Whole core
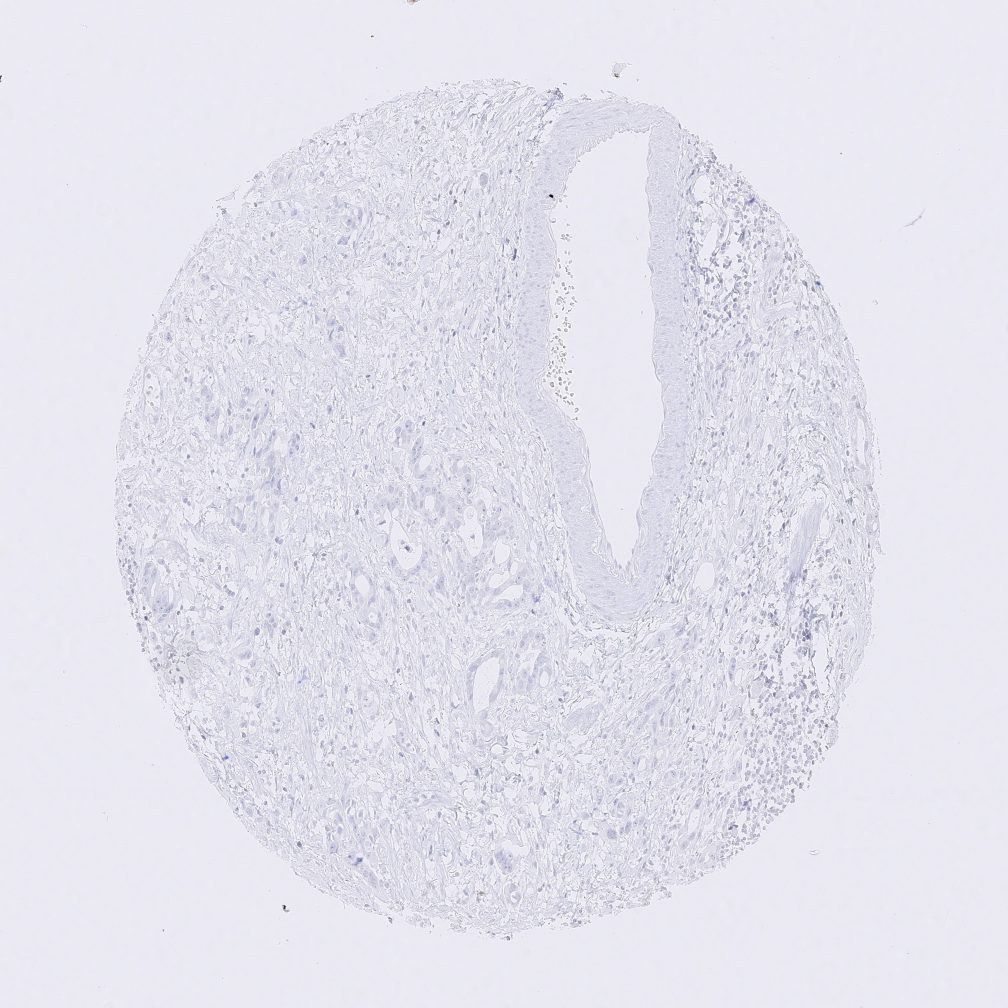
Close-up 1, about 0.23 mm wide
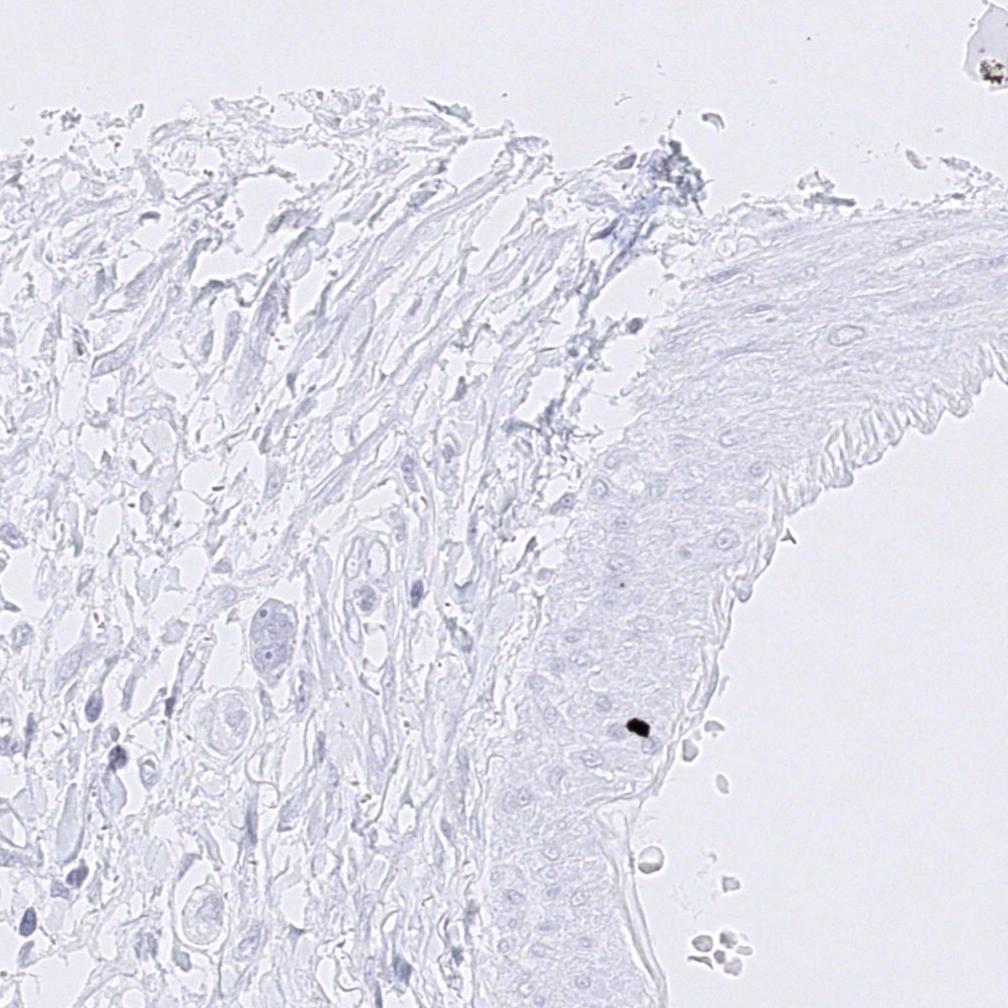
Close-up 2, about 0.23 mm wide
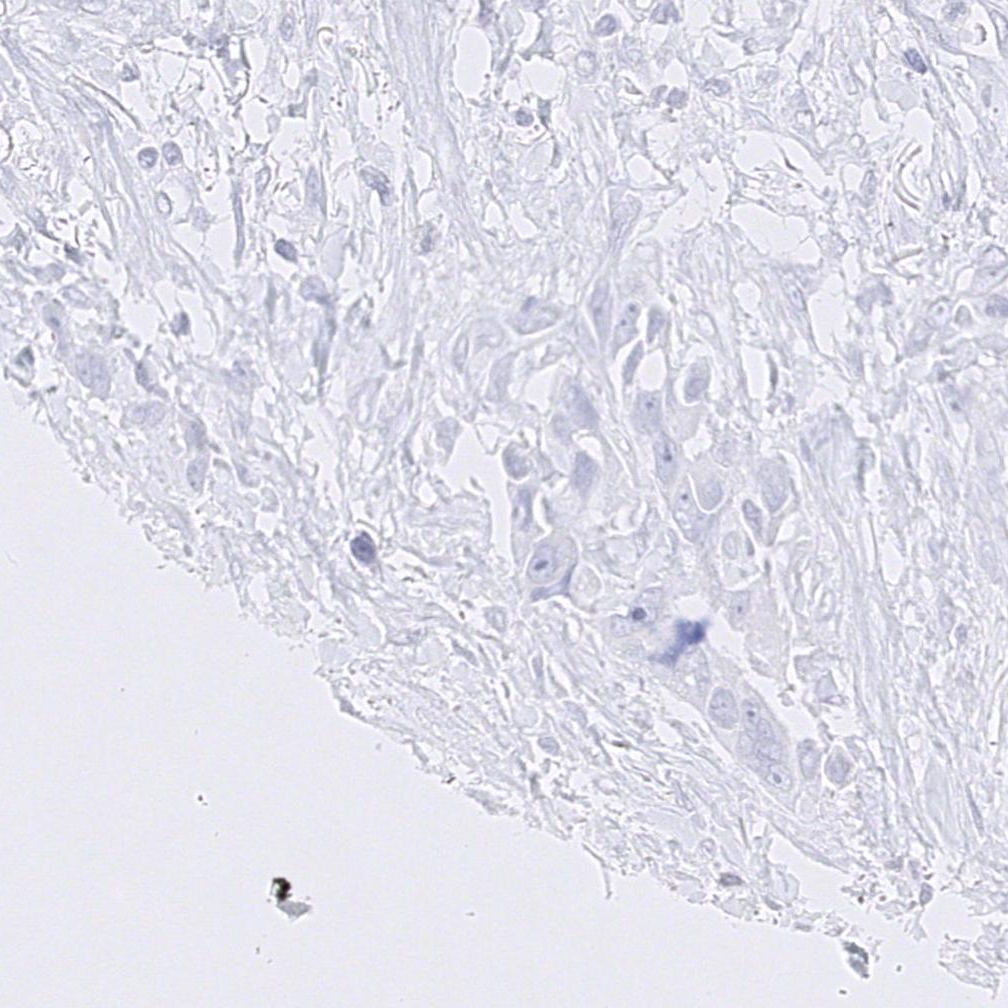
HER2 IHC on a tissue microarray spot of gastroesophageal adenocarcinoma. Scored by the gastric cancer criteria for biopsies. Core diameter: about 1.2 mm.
IHC score 0, defined as no membrane staining, or staining in fewer than 5 tumor cells. The result is negative.